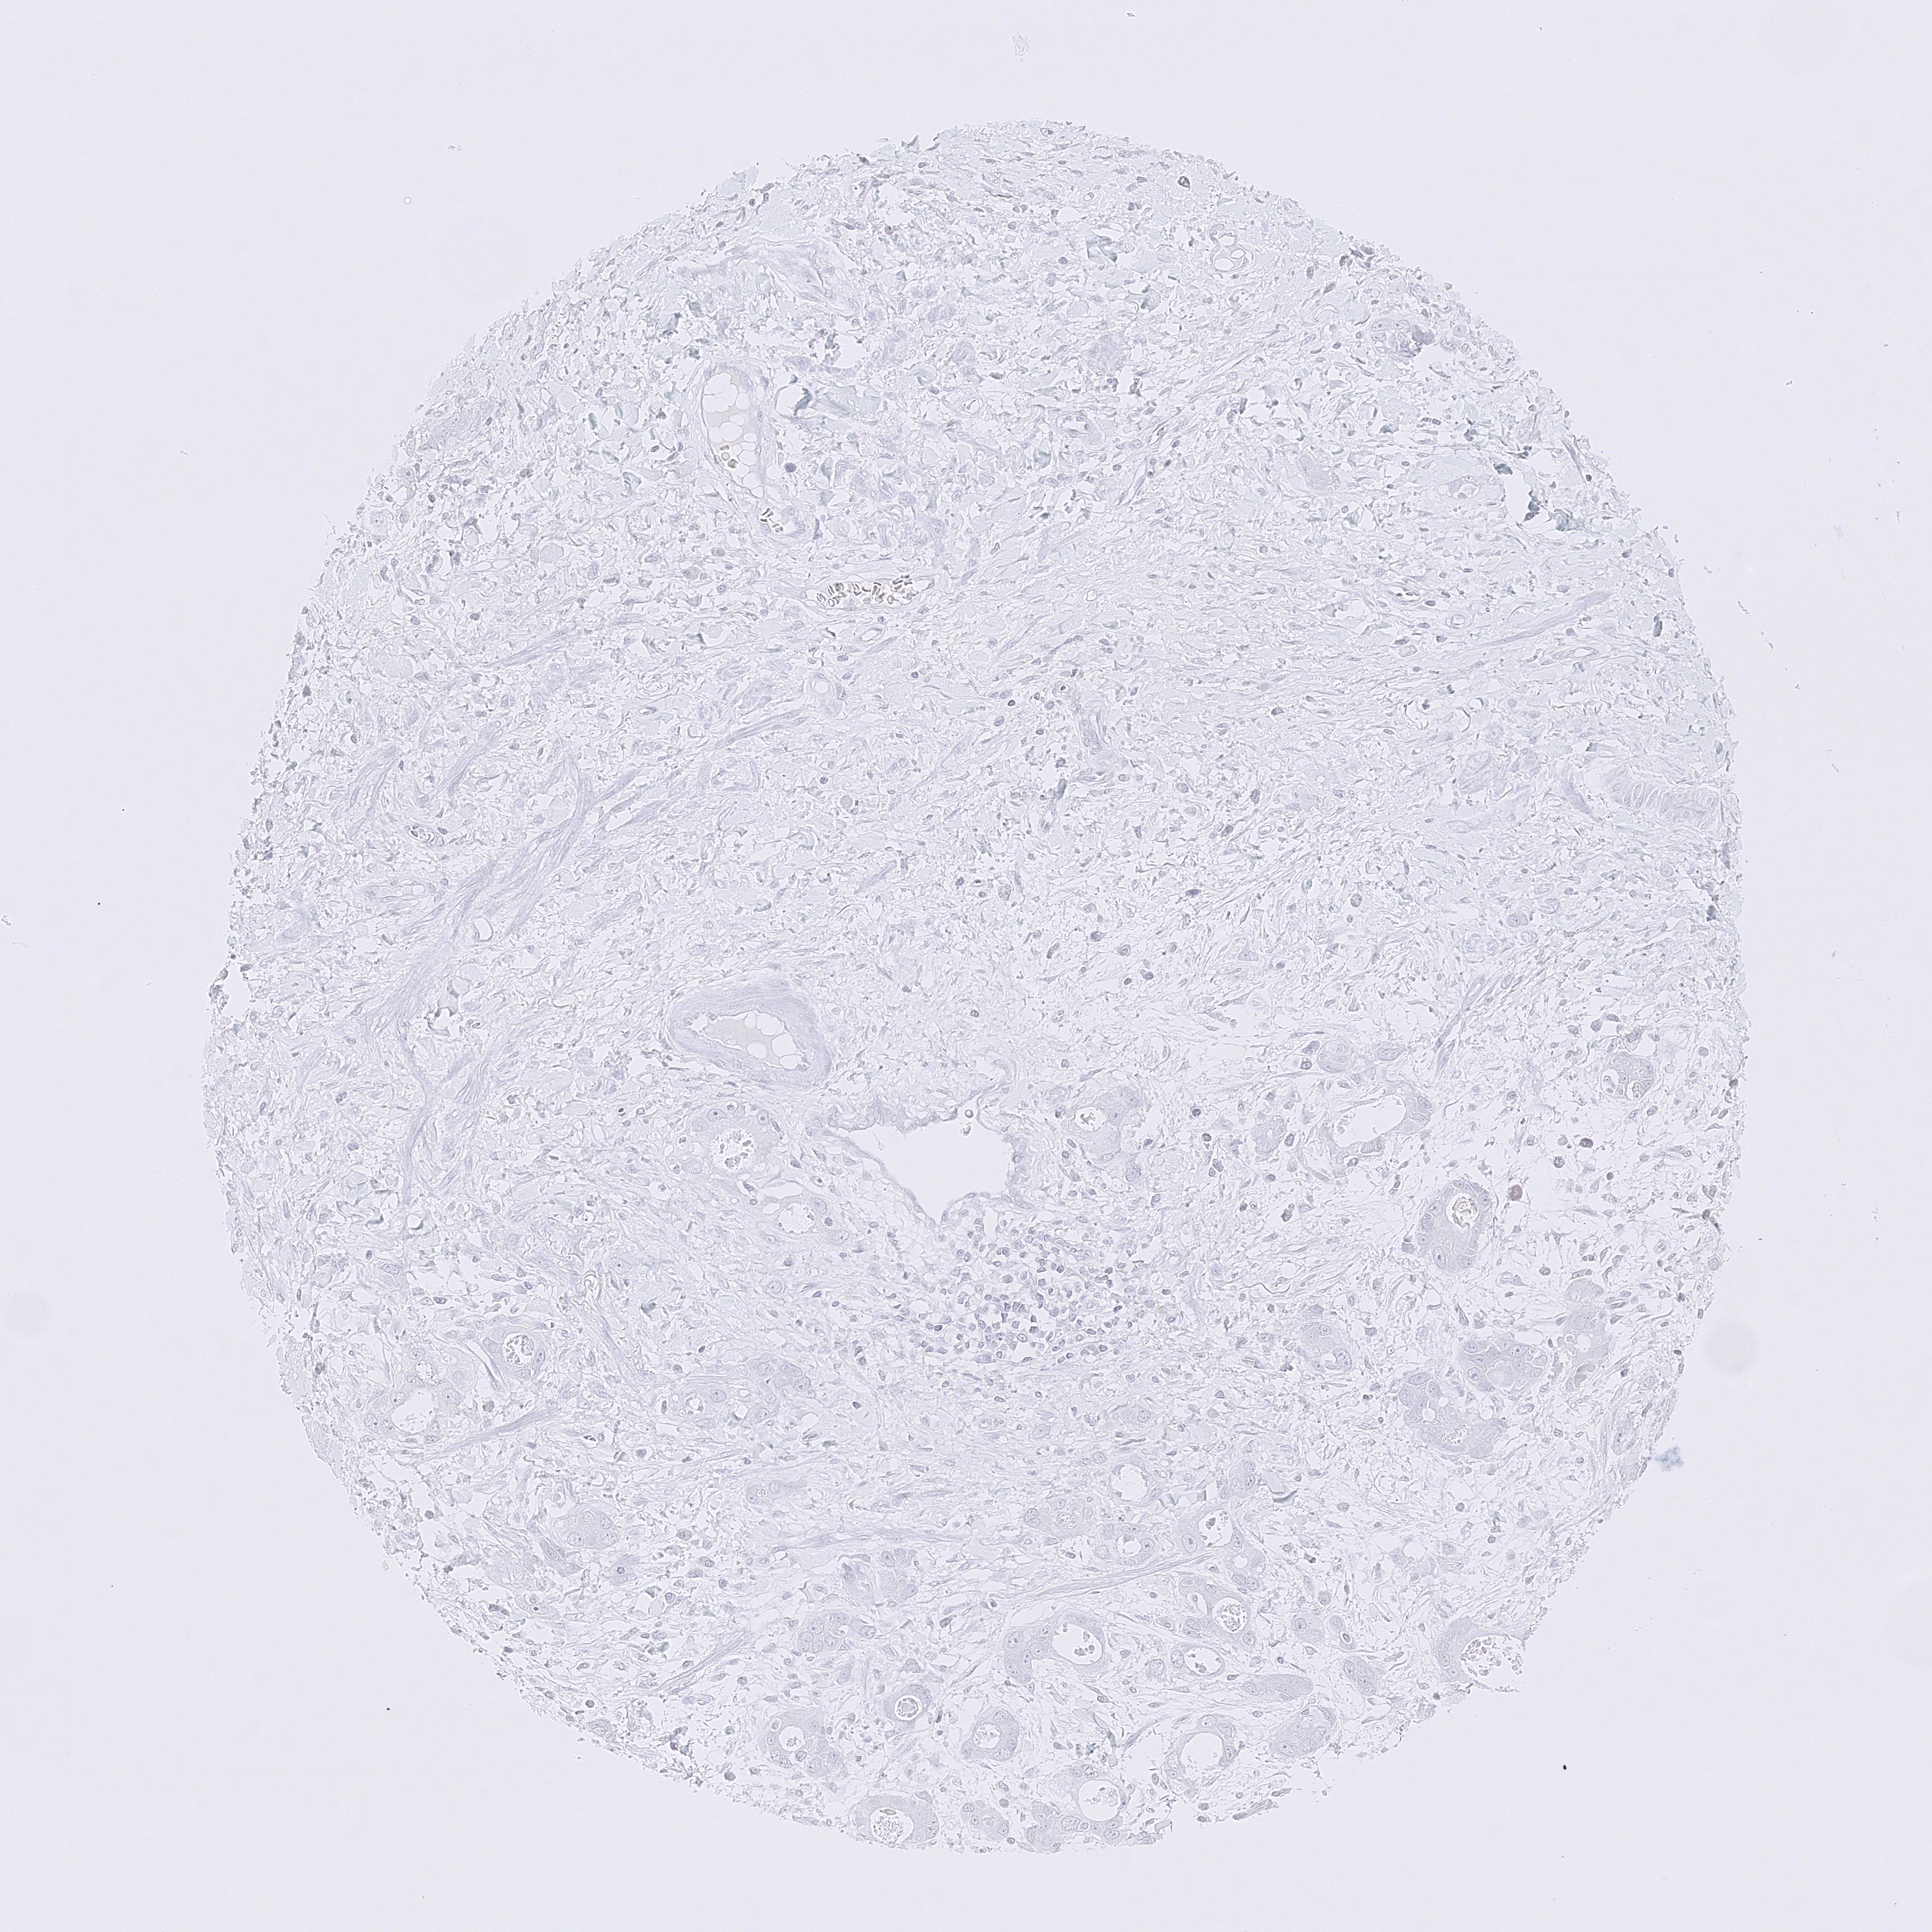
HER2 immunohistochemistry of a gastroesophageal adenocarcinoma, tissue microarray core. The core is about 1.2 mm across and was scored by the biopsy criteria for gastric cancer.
Score 1+, which is negative.